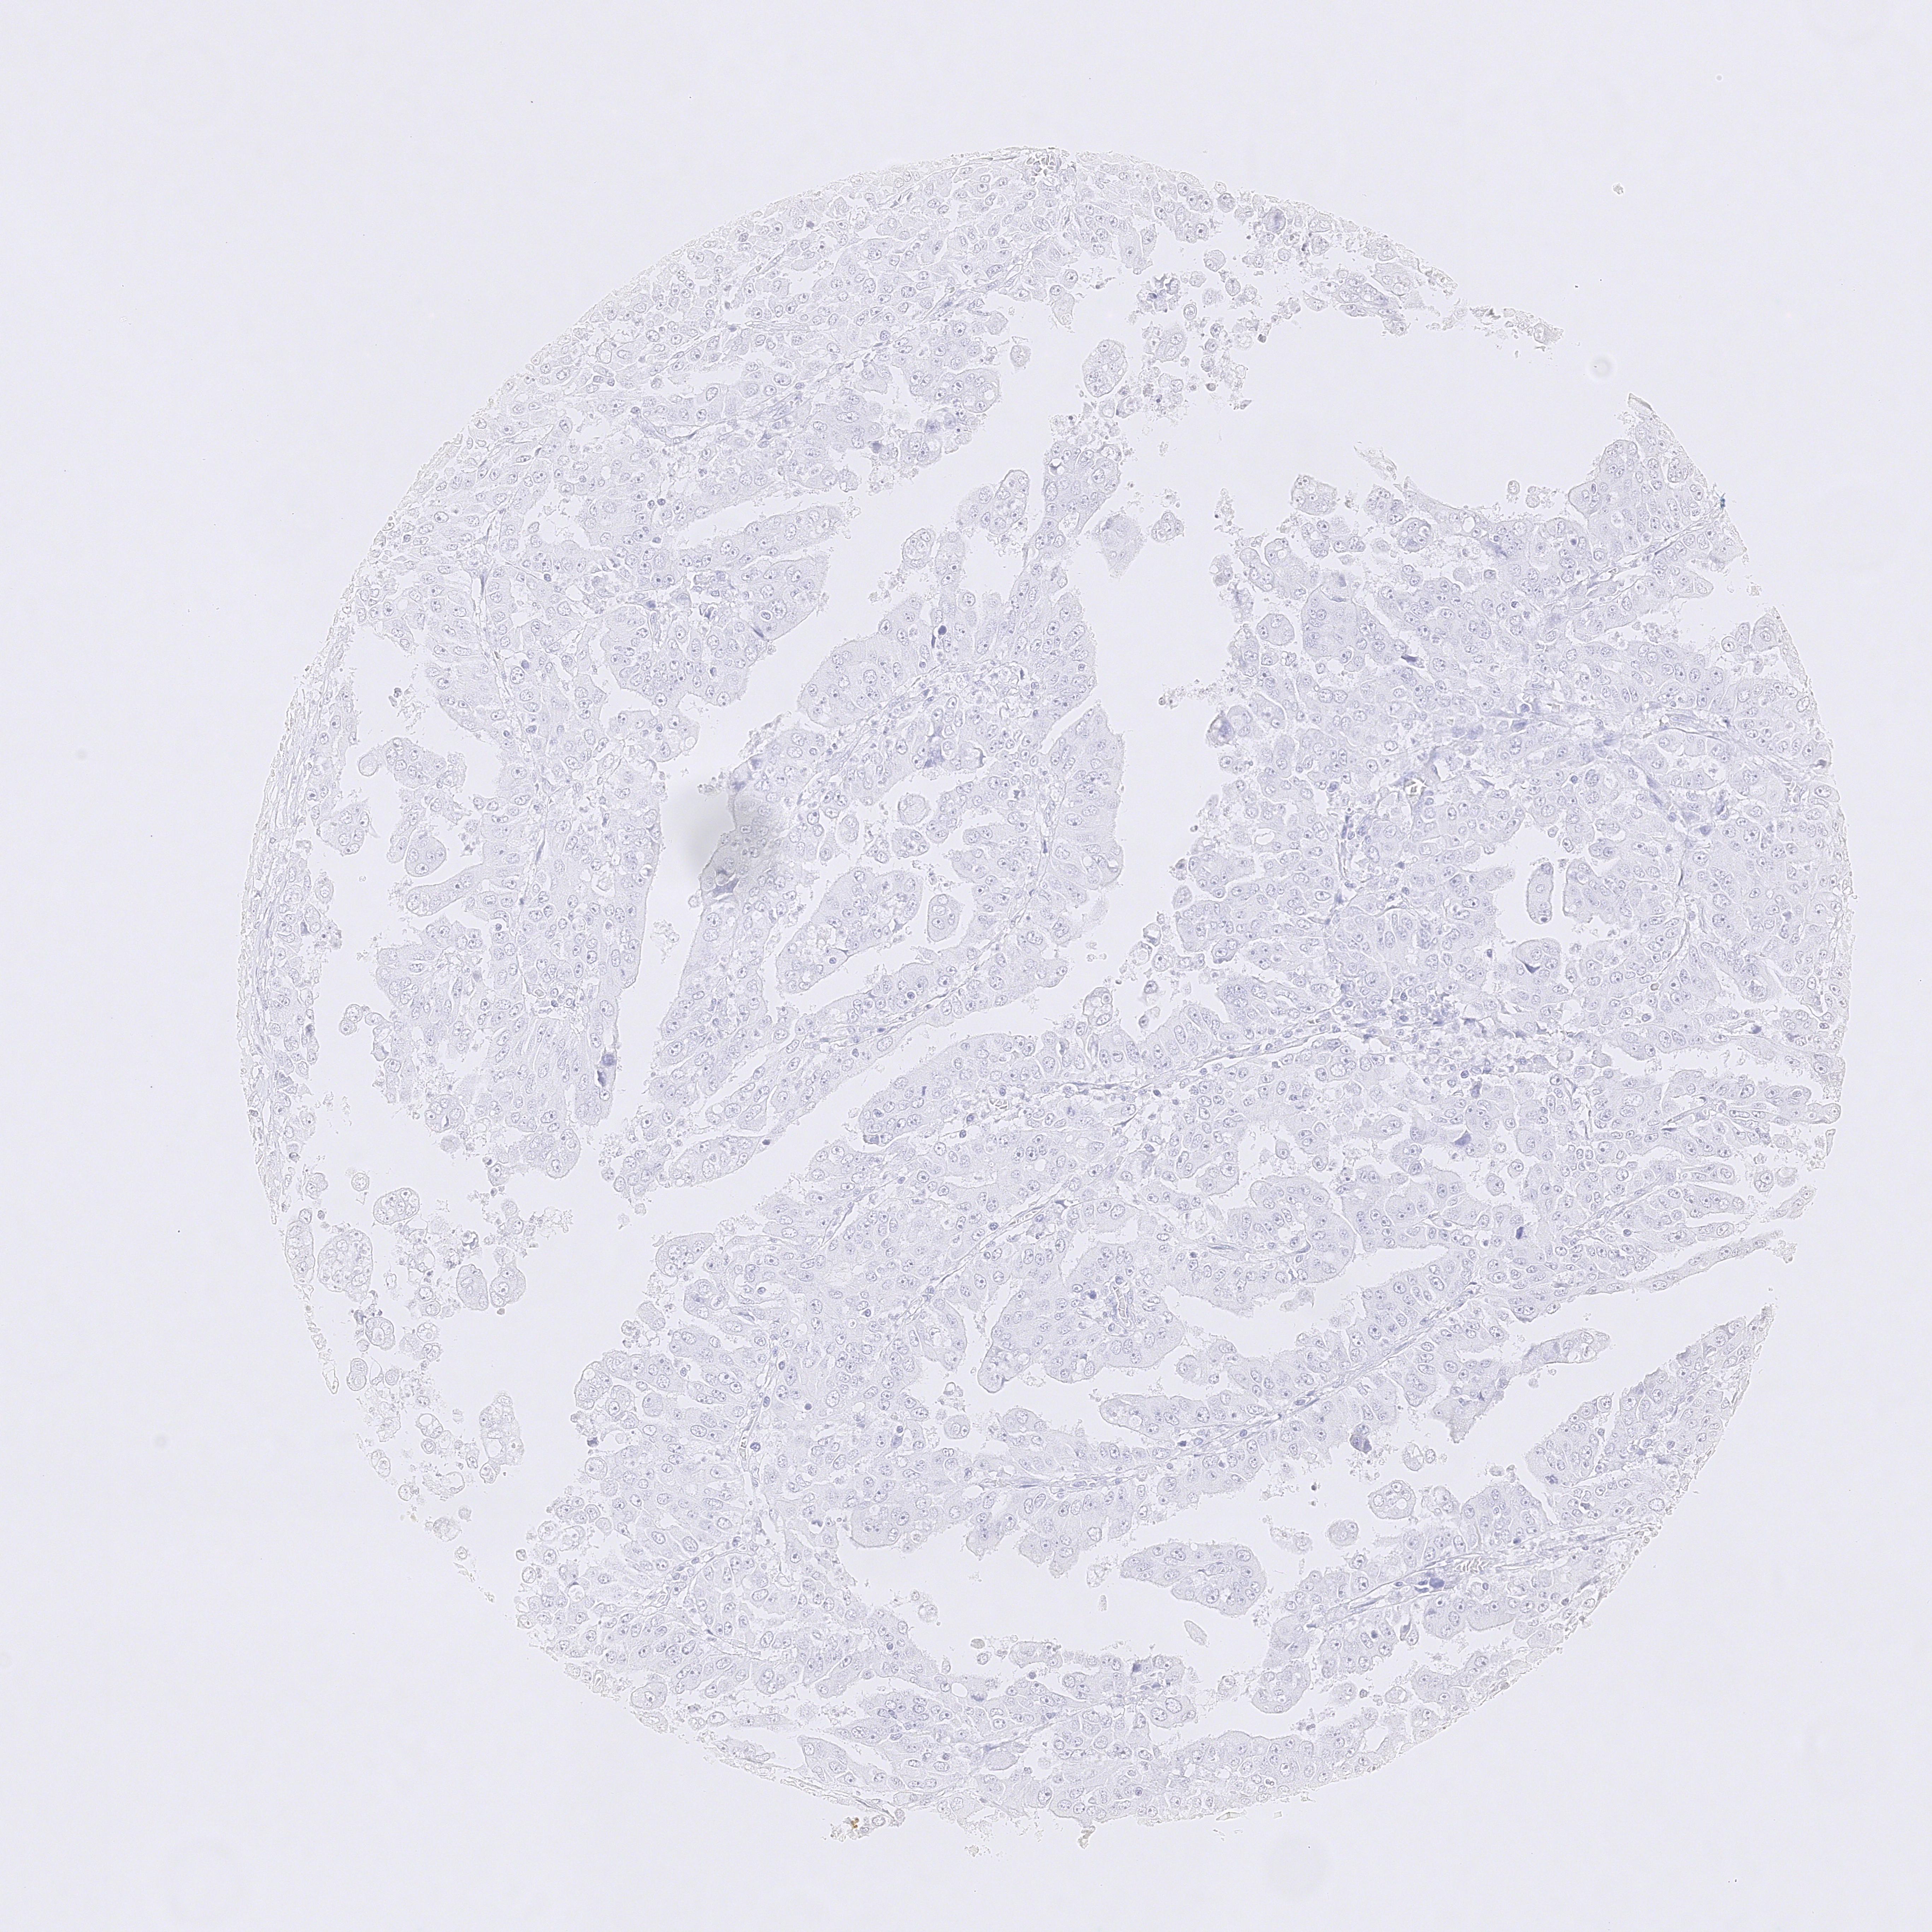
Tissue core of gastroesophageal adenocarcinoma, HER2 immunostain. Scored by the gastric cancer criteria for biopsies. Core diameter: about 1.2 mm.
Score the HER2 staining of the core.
HER2 IHC score: 0 (negative).